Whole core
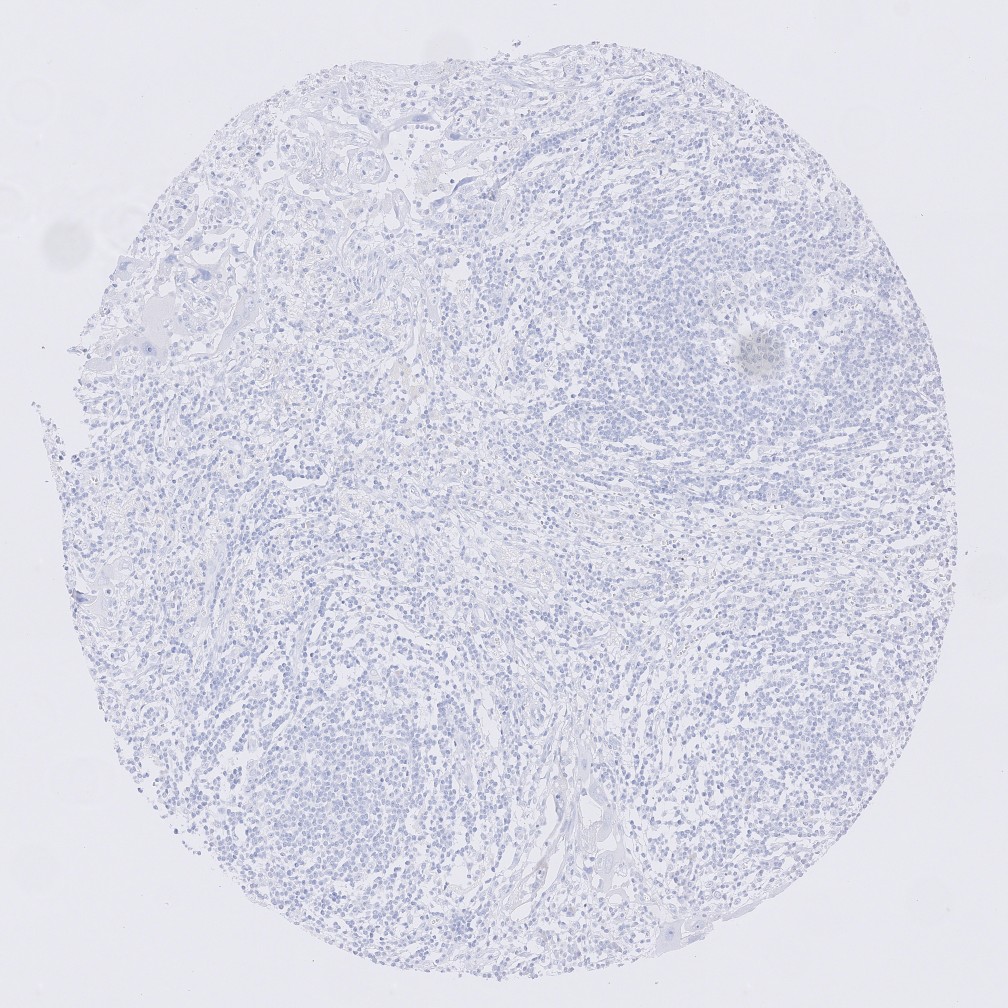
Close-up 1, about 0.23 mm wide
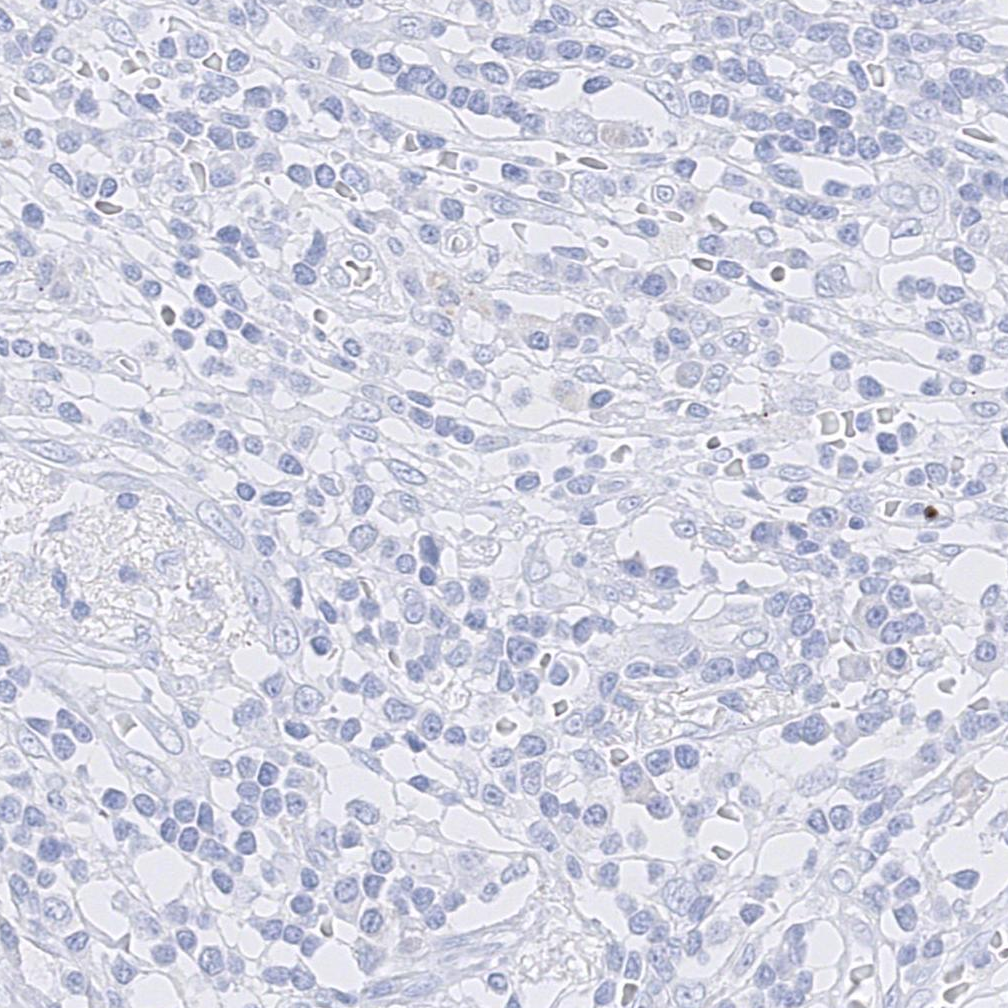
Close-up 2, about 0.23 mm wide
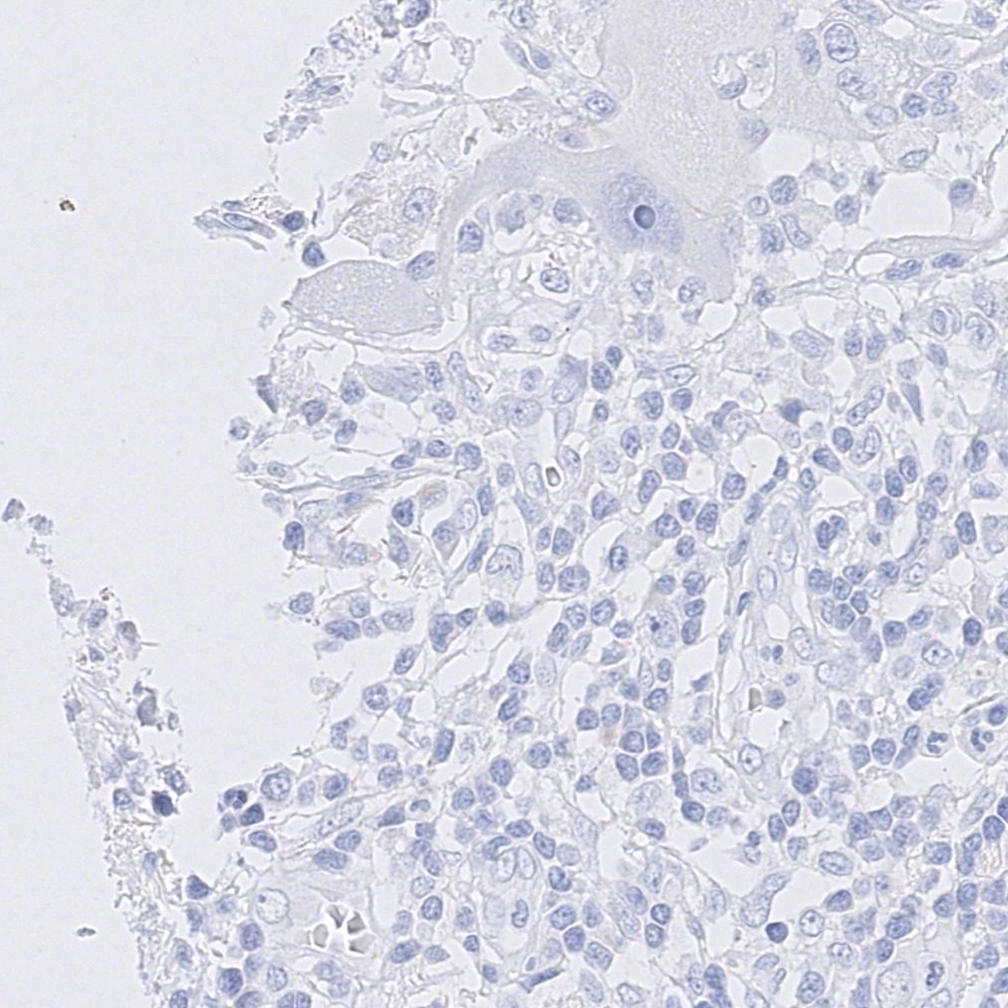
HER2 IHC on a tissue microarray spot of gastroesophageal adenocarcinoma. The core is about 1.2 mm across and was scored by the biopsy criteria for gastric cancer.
HER2 status: negative